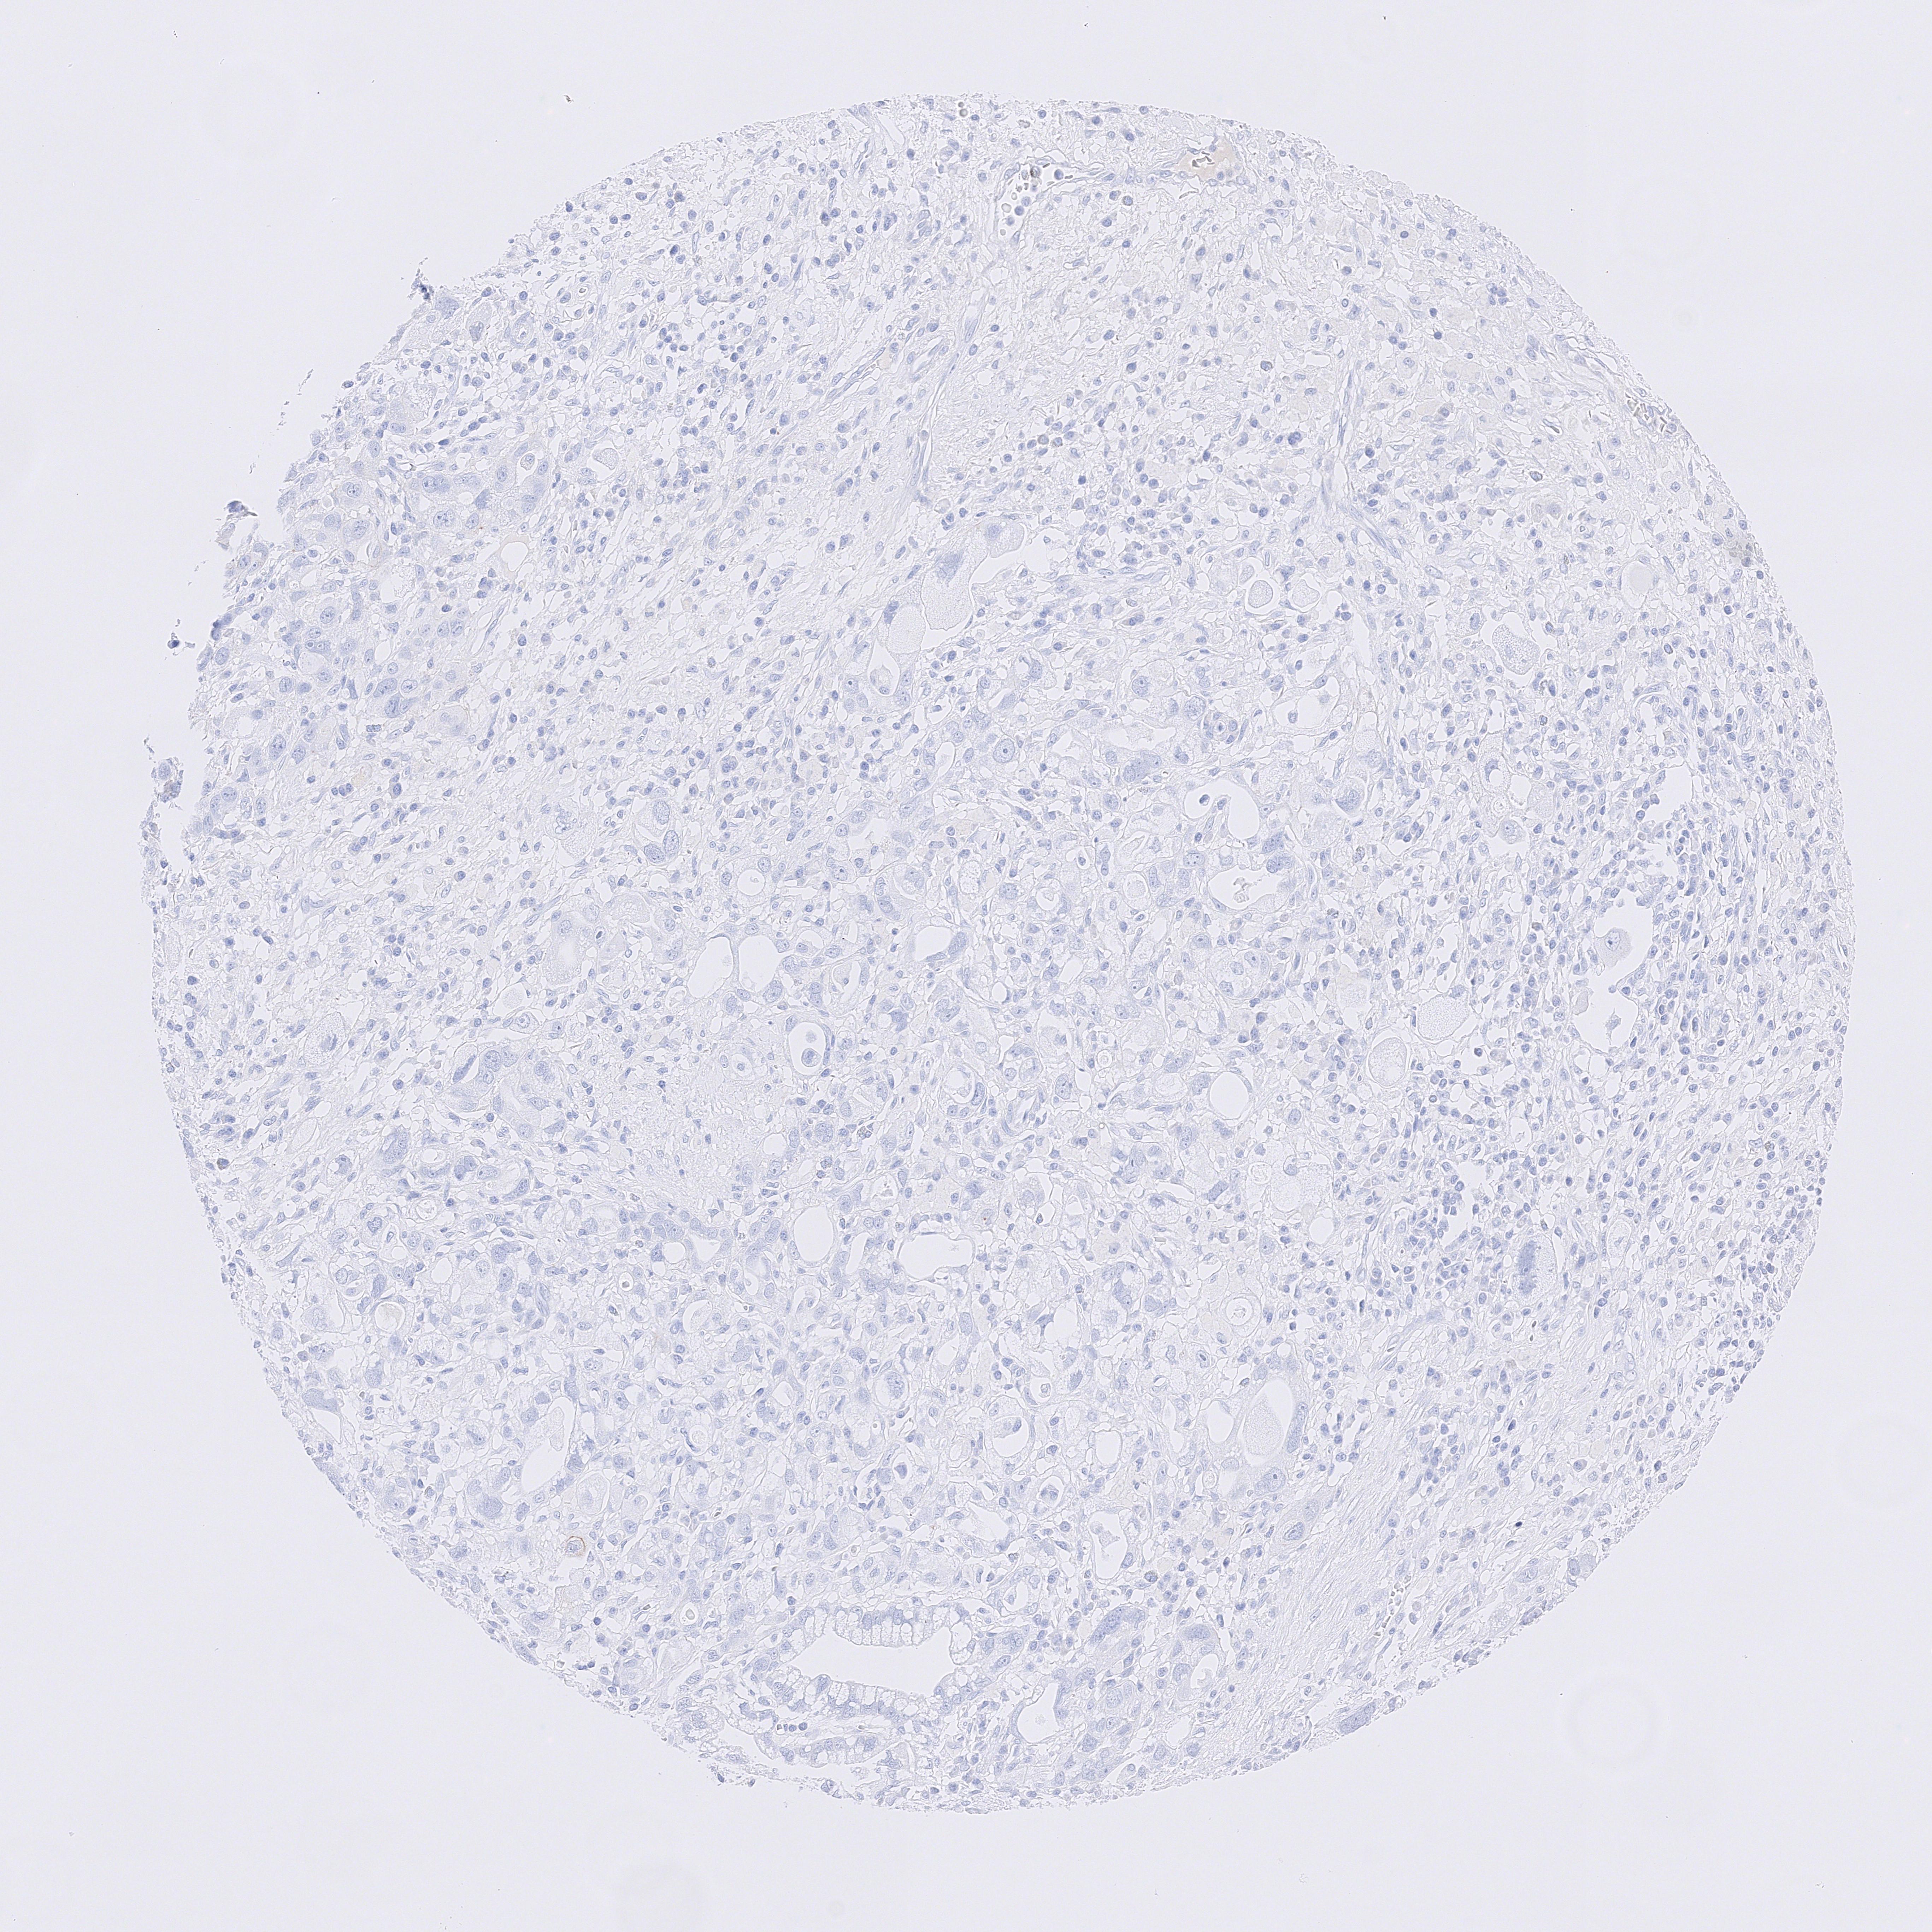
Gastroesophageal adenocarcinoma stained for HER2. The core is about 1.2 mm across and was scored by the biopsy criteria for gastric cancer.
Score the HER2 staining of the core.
IHC score 0, negative.